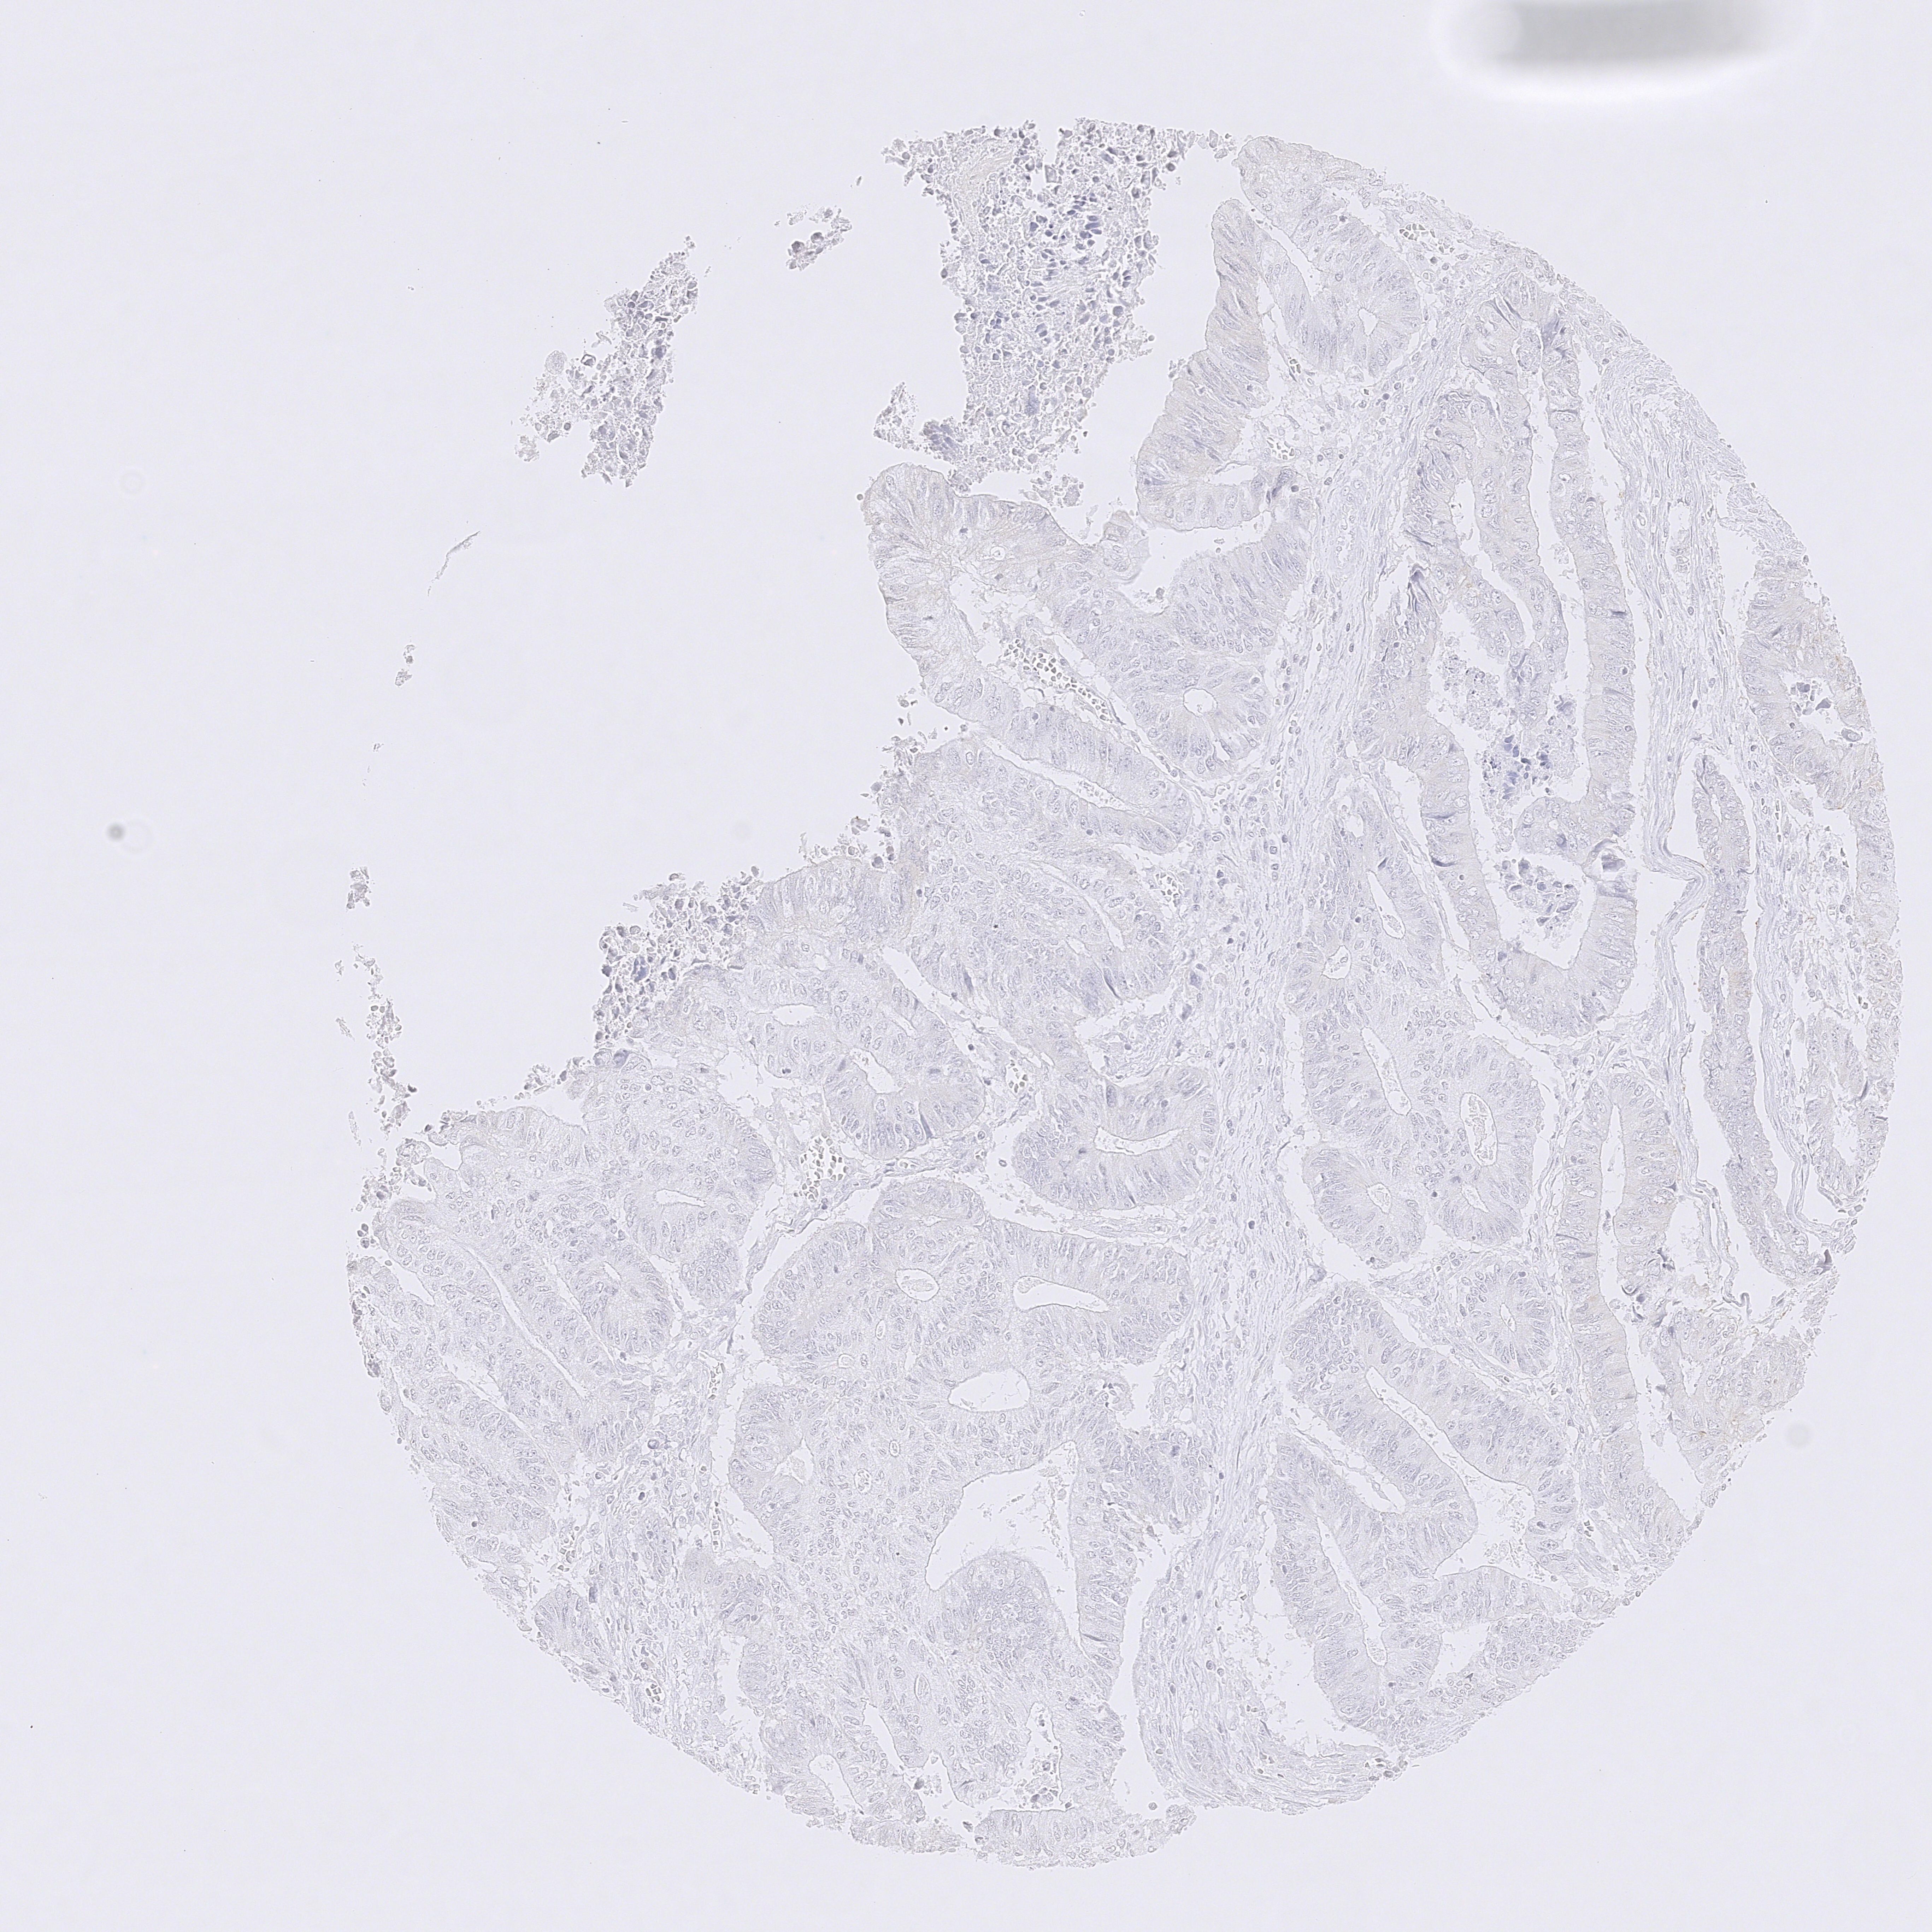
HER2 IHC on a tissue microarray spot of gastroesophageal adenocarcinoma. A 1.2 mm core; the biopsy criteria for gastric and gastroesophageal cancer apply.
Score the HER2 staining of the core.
IHC score: 0 (negative).